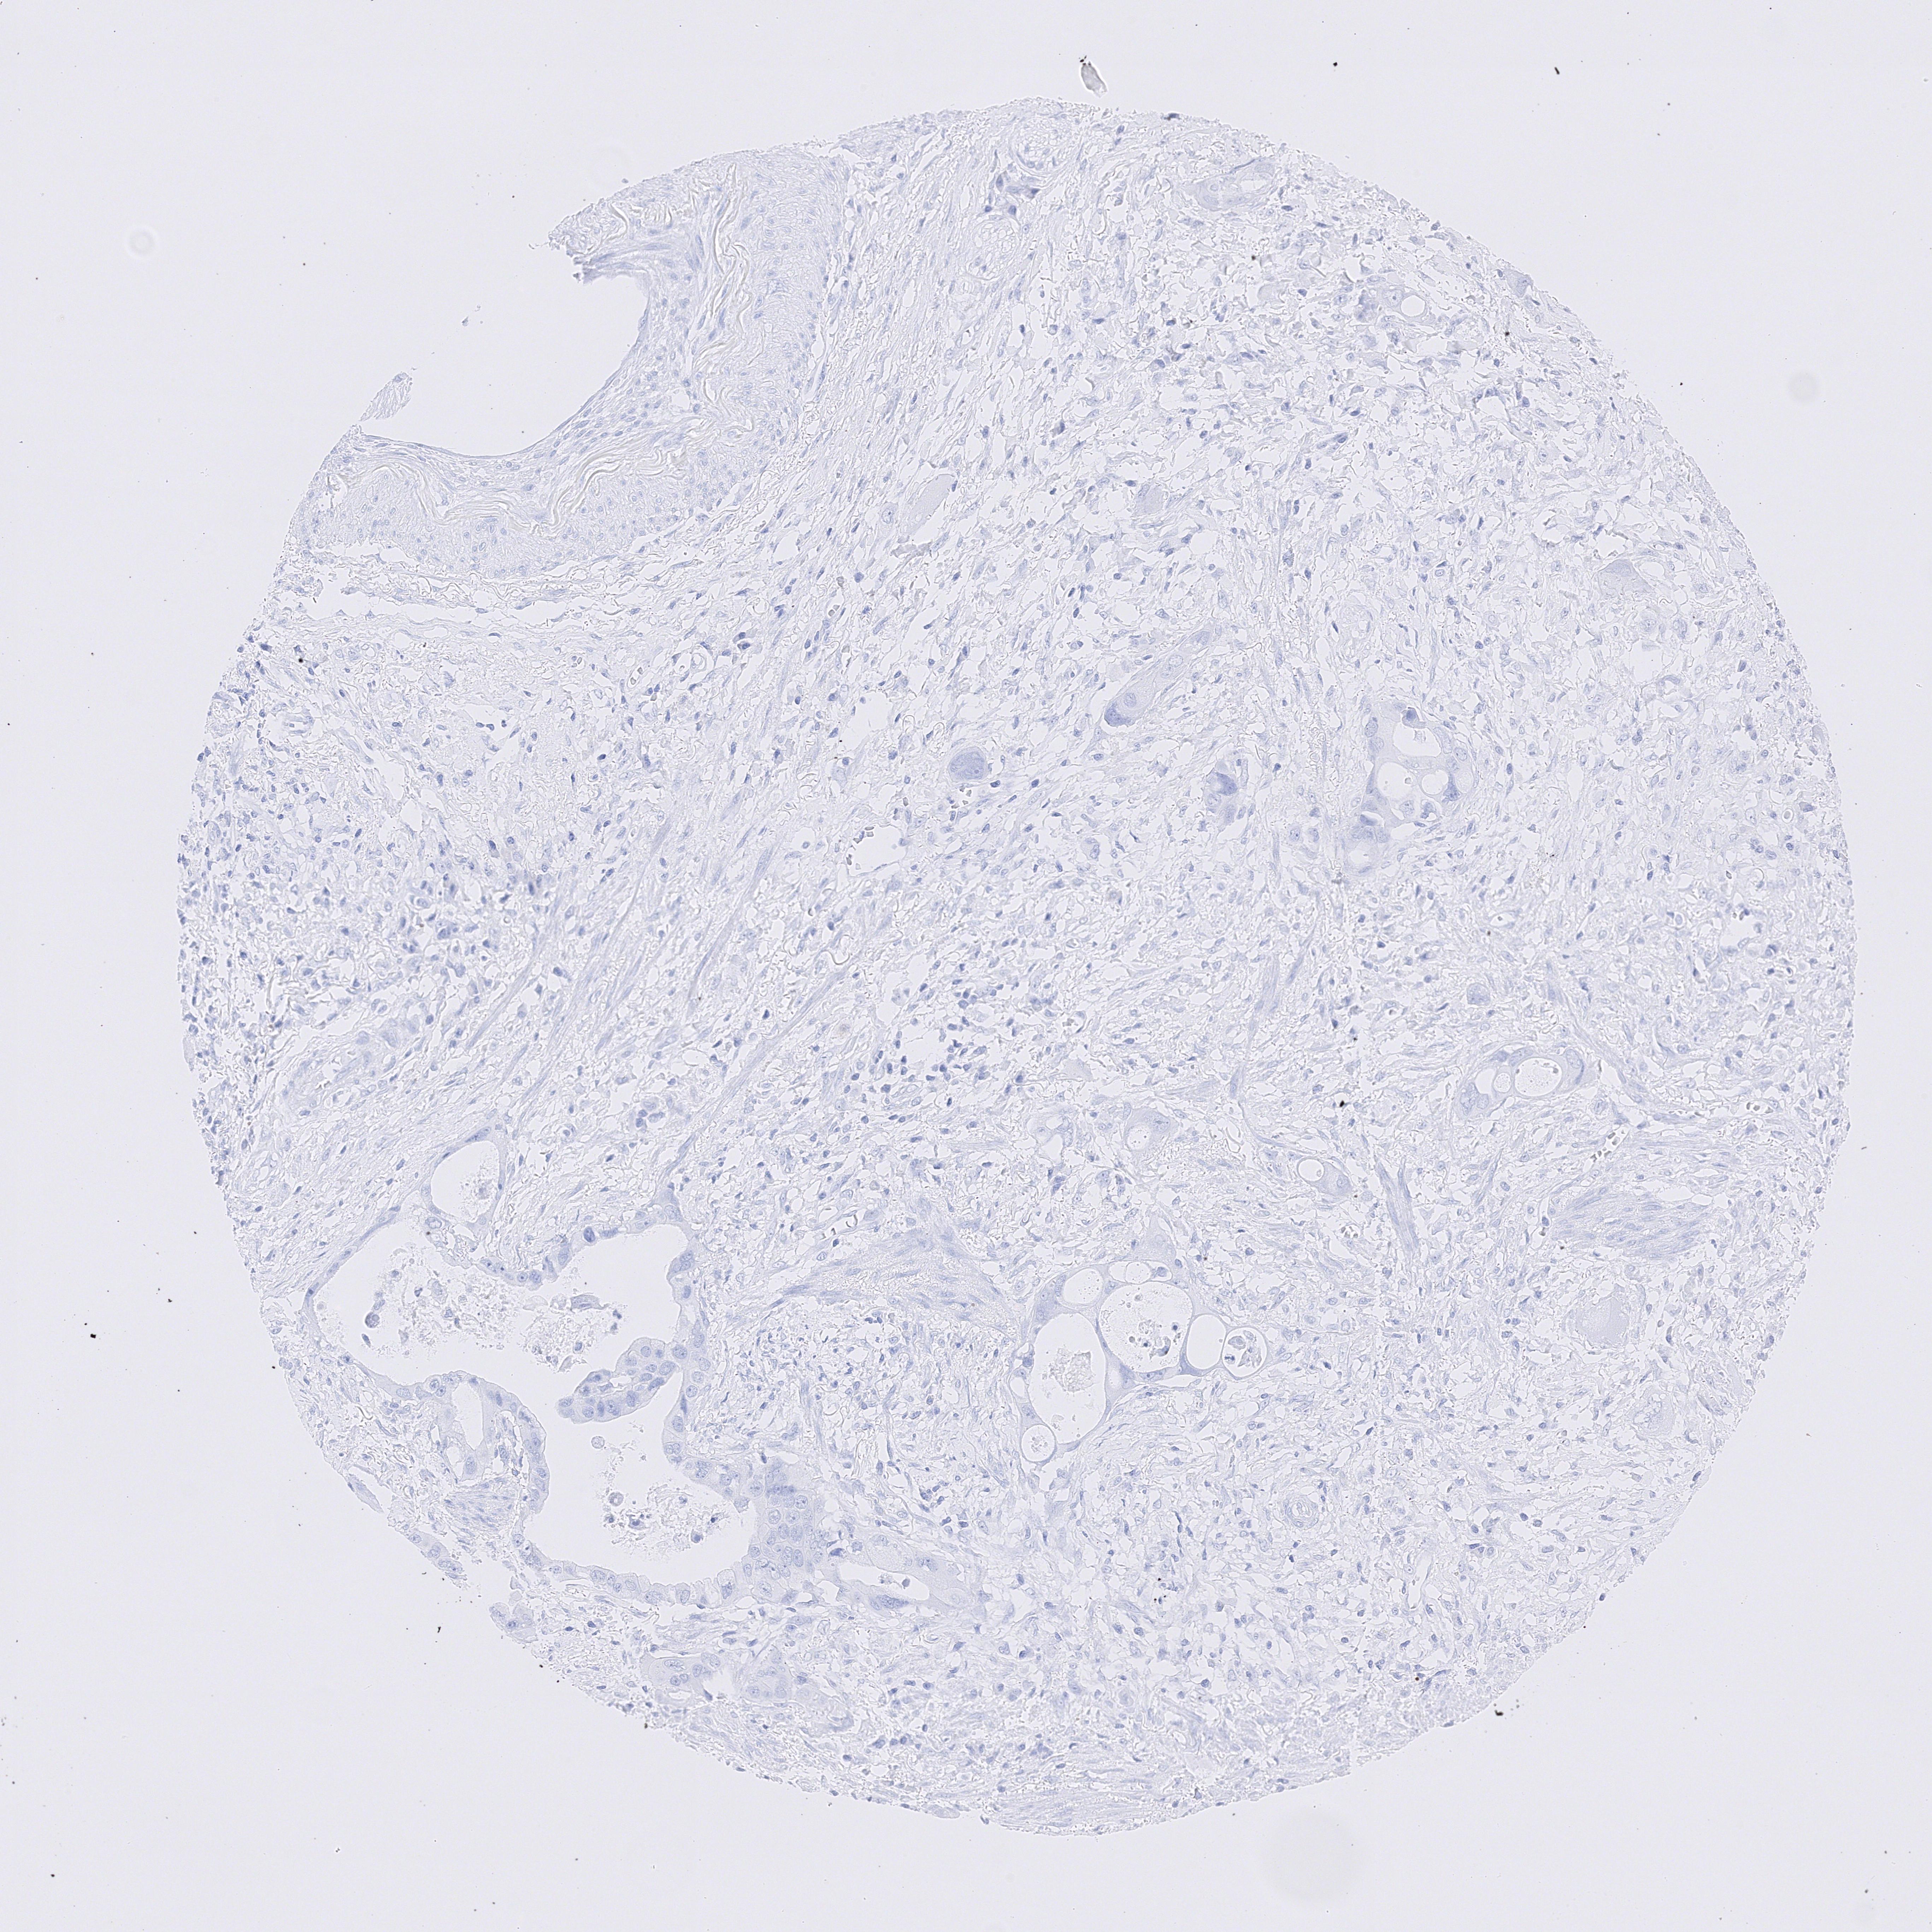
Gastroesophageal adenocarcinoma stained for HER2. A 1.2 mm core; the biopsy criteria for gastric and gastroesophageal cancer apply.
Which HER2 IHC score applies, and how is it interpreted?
HER2 score 0, negative.